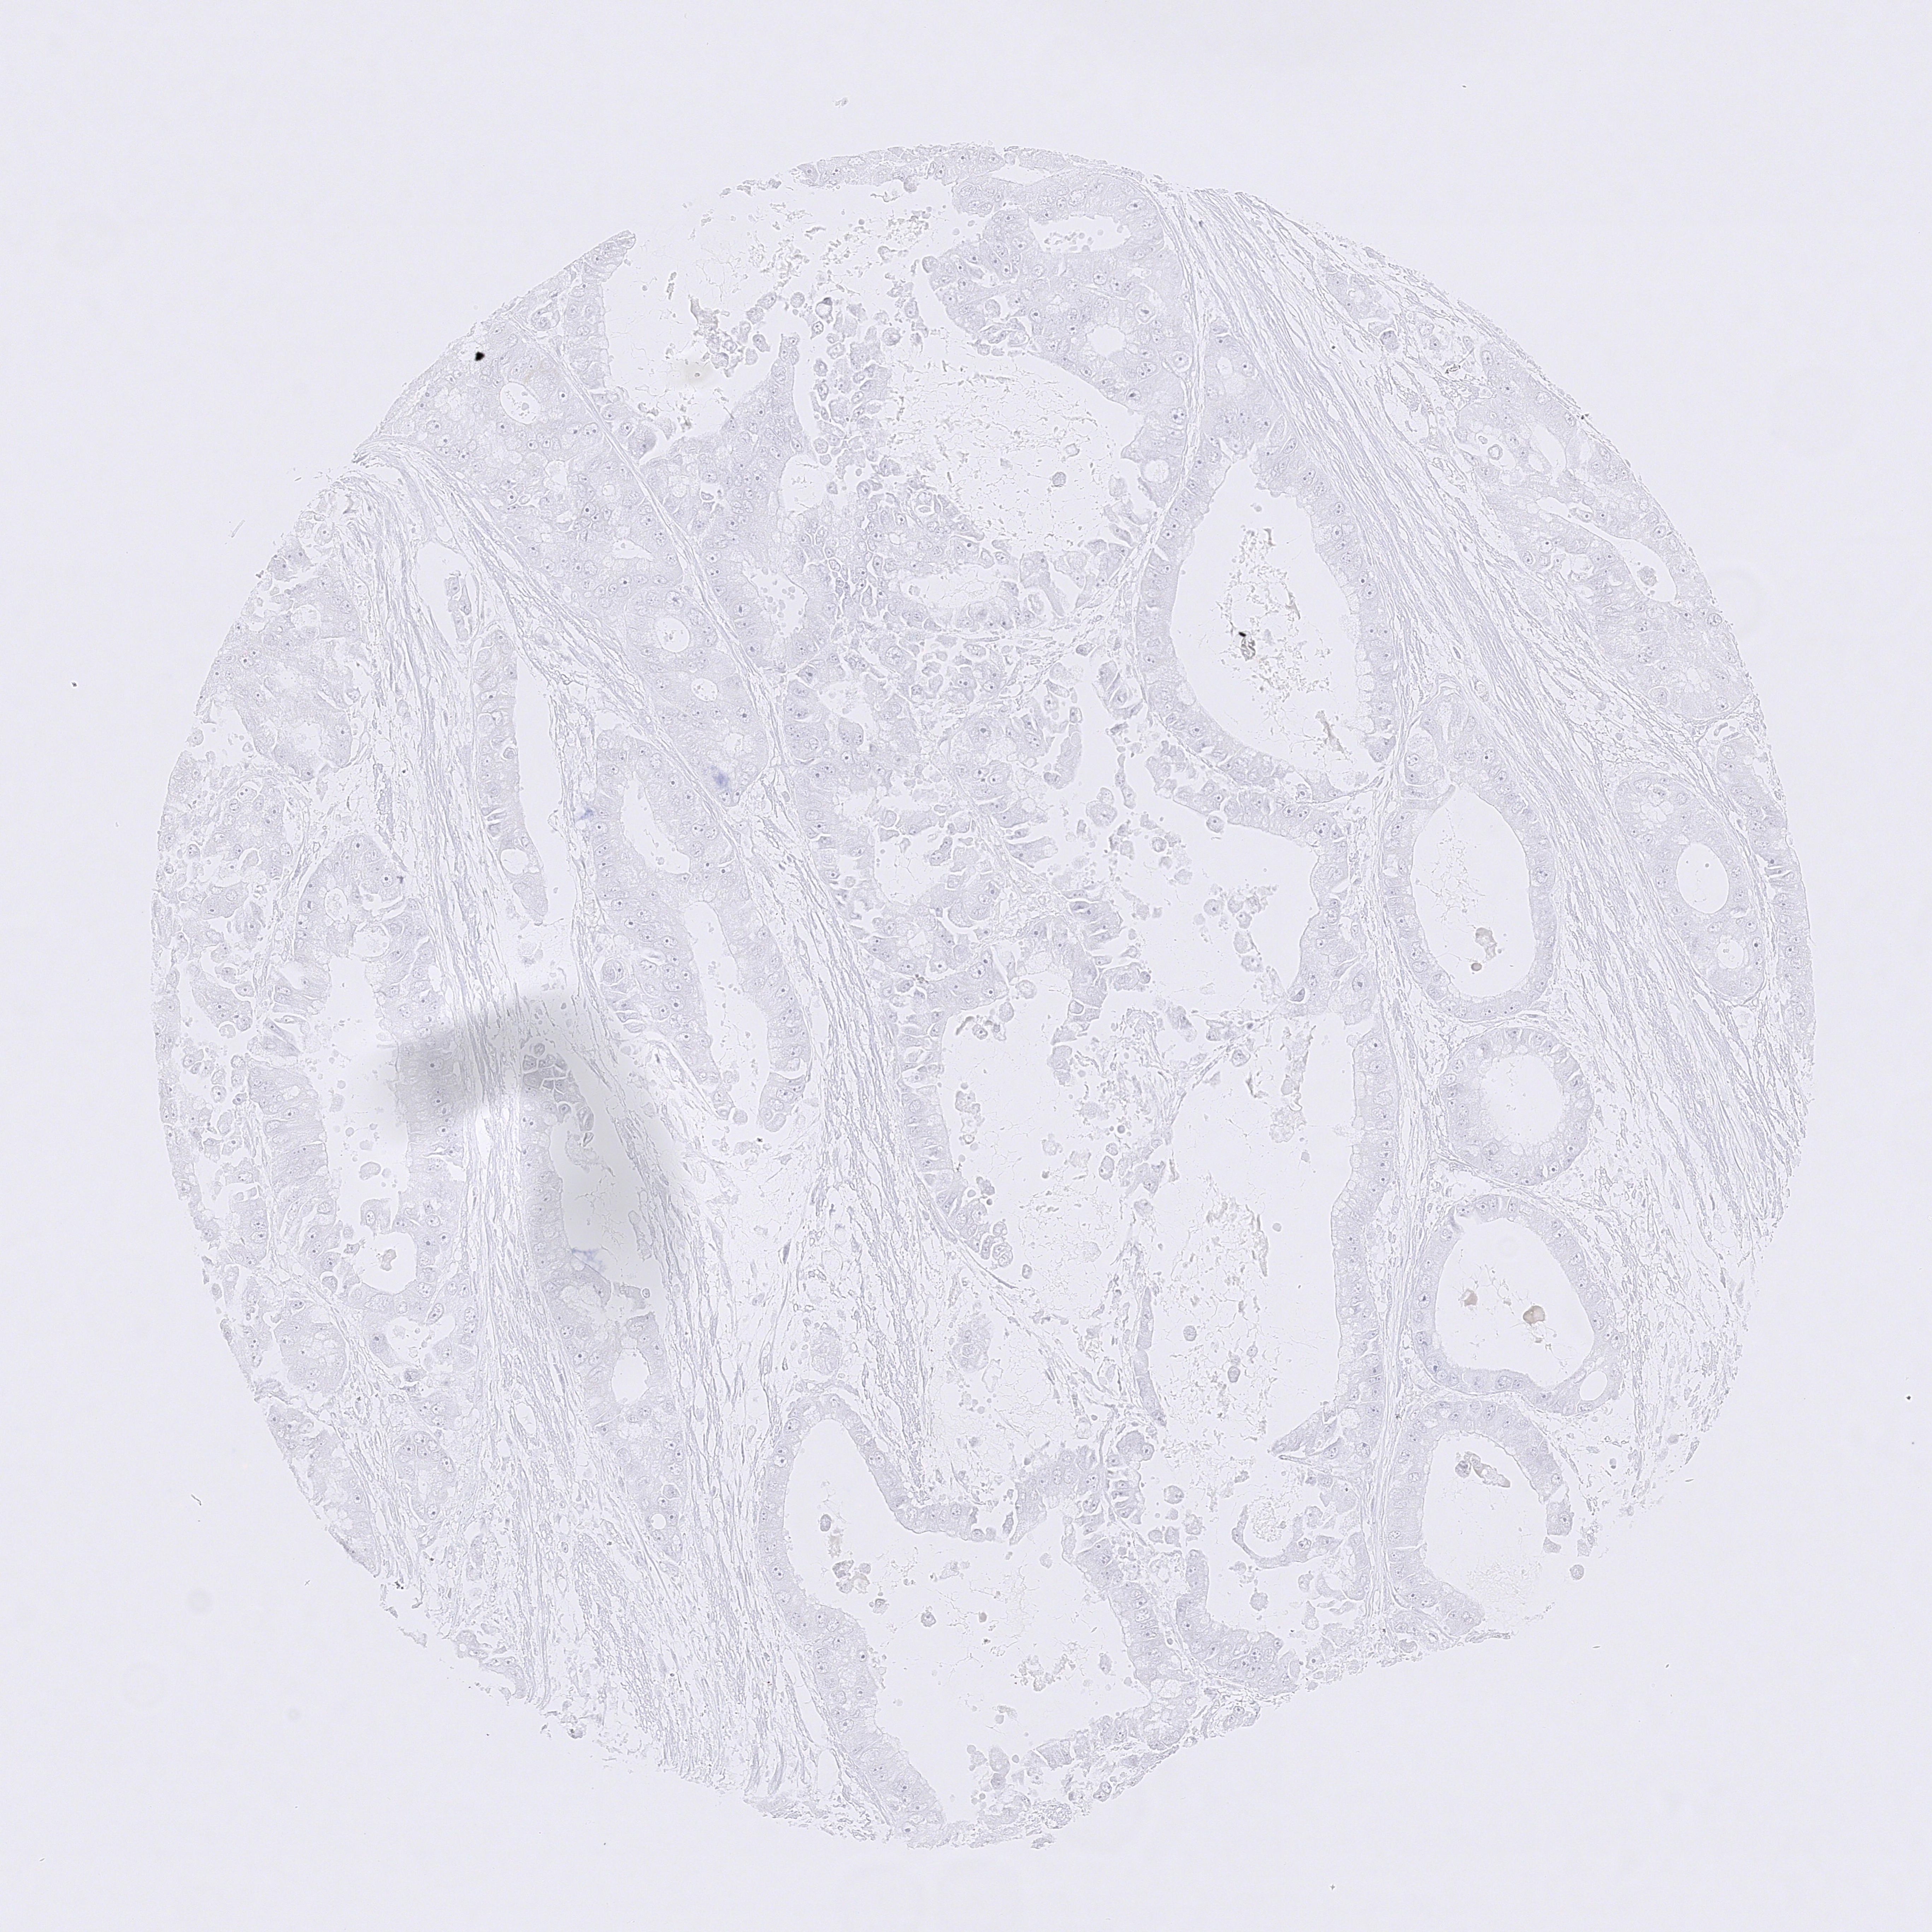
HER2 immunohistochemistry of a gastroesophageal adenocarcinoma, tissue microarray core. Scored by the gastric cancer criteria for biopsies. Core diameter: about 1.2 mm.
IHC score: 0 (negative).